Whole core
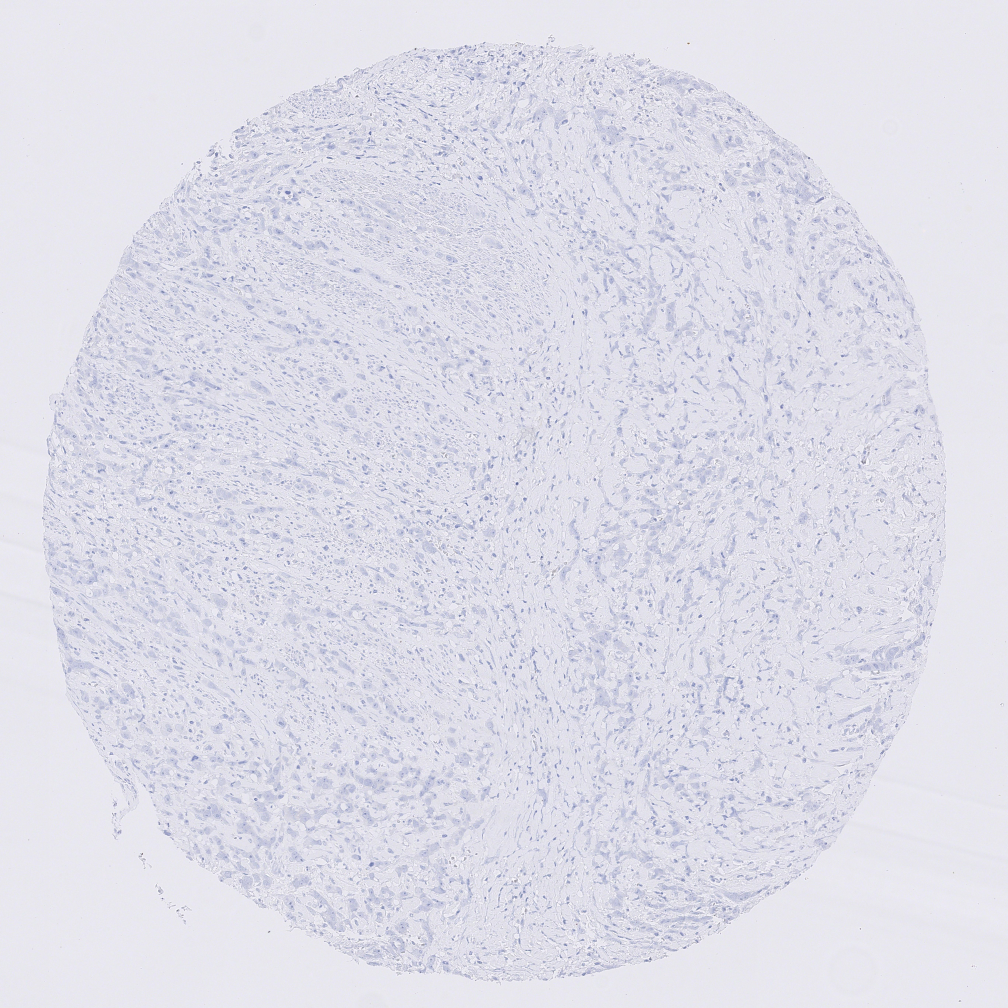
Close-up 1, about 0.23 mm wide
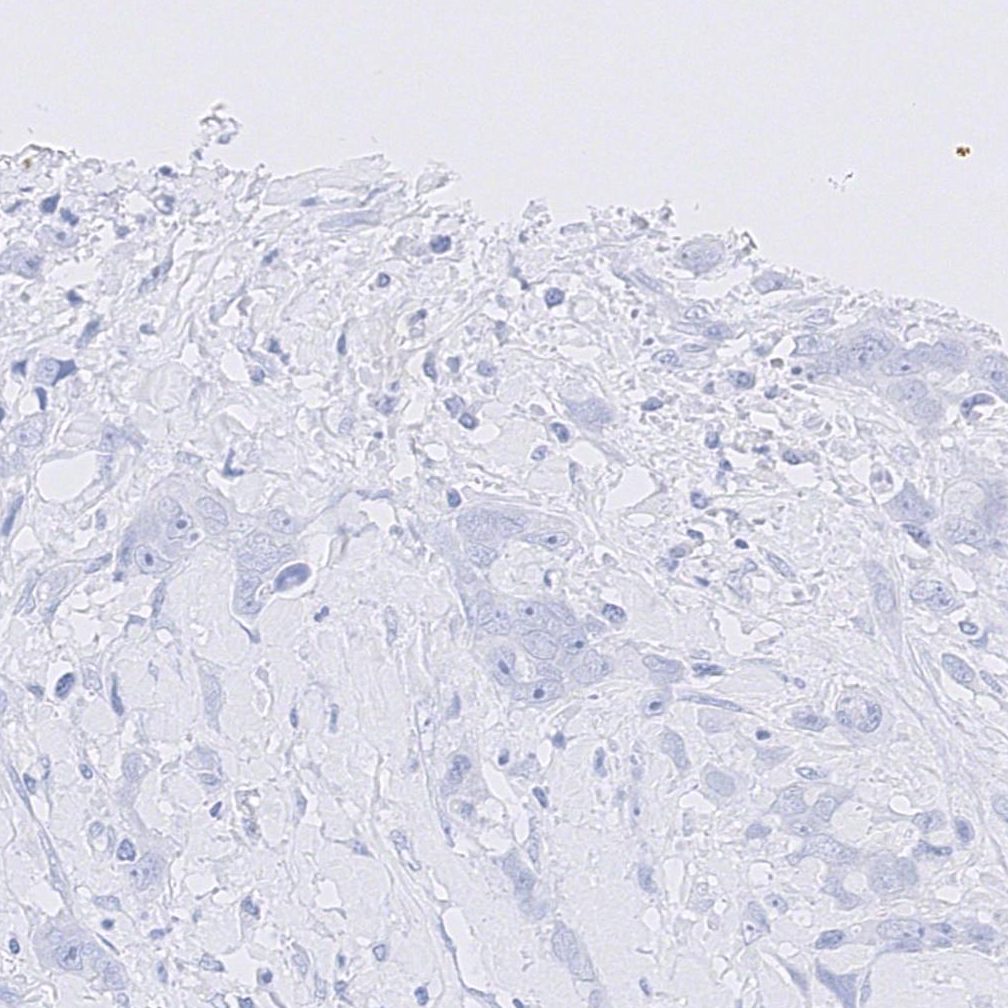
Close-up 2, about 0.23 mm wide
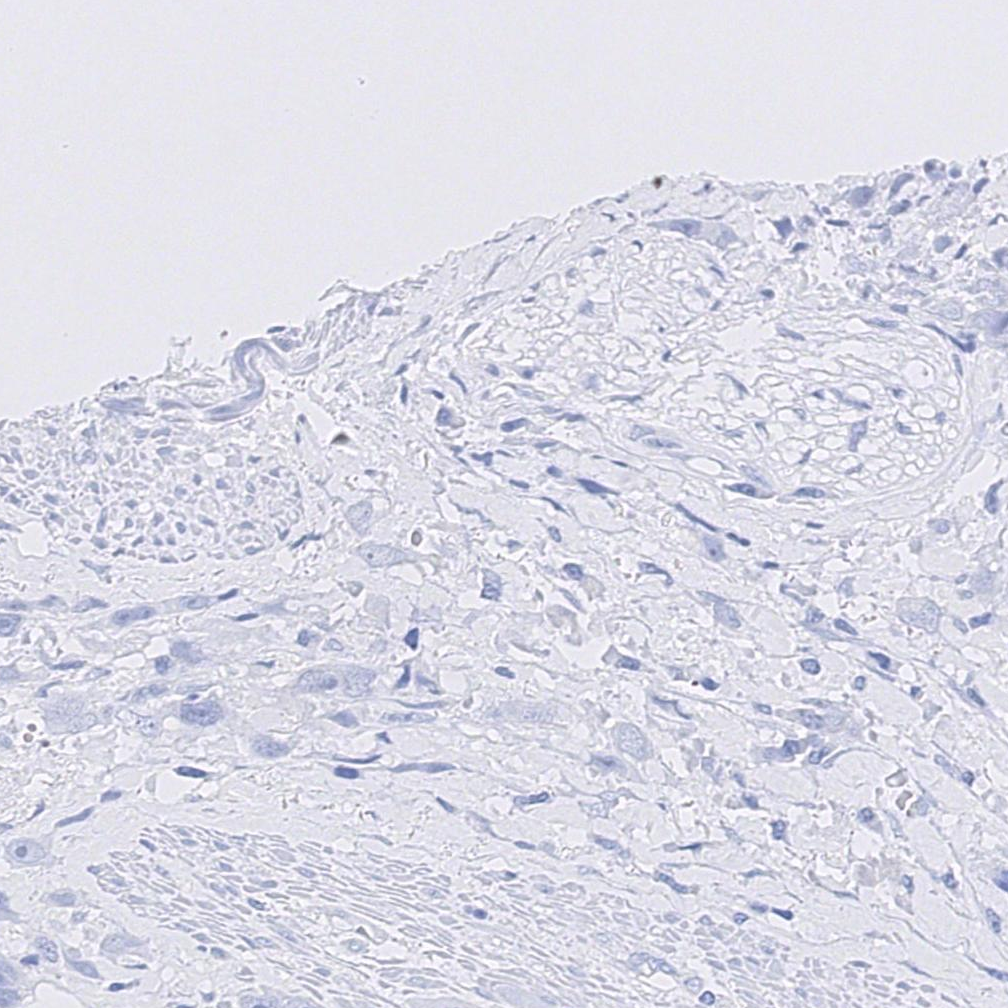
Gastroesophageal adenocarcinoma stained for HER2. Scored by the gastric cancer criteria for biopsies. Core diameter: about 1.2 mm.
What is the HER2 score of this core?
IHC score 0, defined as no group of 5 or more tumor cells with membrane staining. The result is negative.